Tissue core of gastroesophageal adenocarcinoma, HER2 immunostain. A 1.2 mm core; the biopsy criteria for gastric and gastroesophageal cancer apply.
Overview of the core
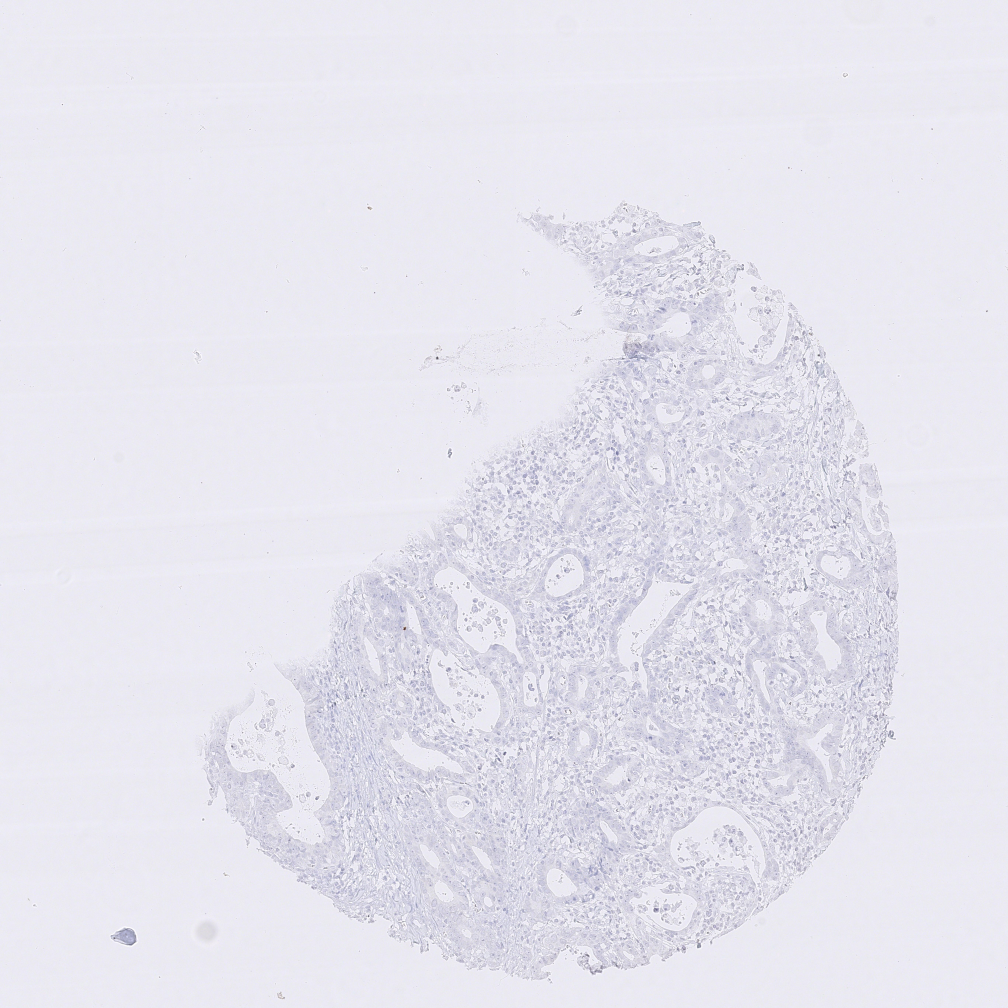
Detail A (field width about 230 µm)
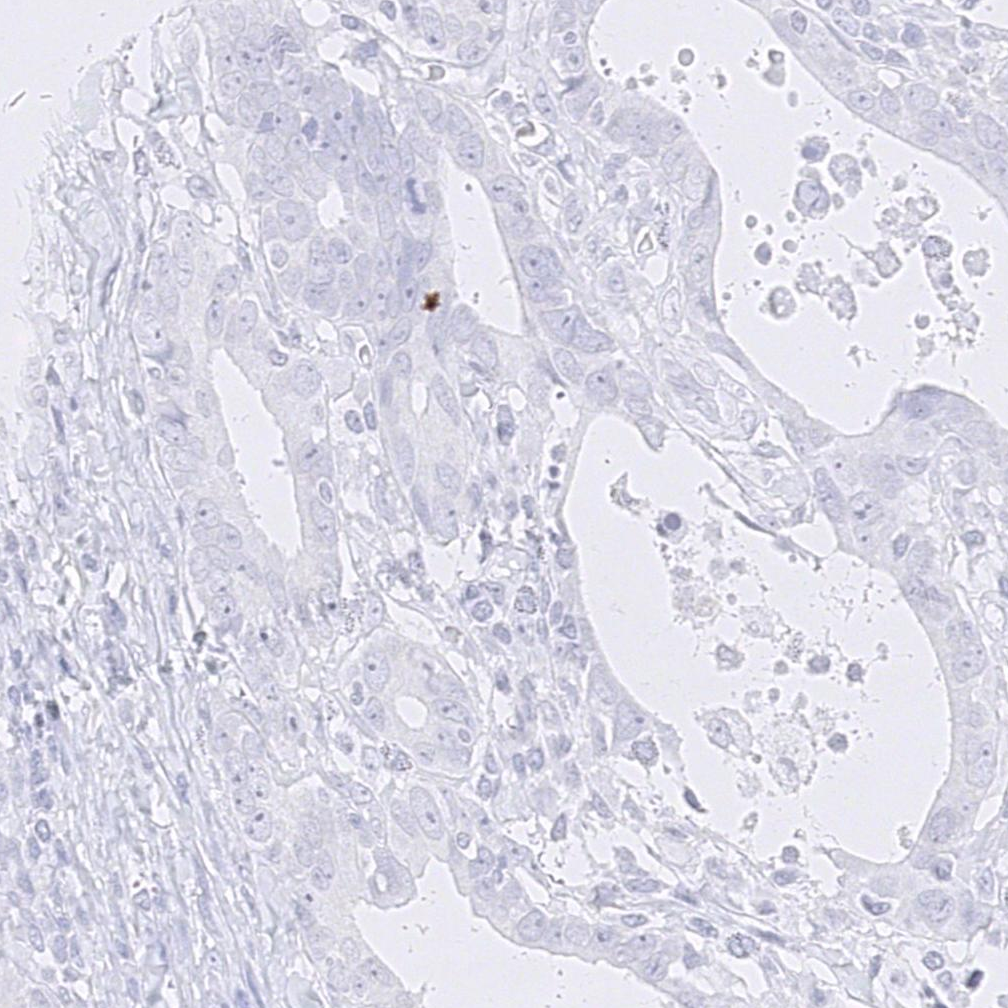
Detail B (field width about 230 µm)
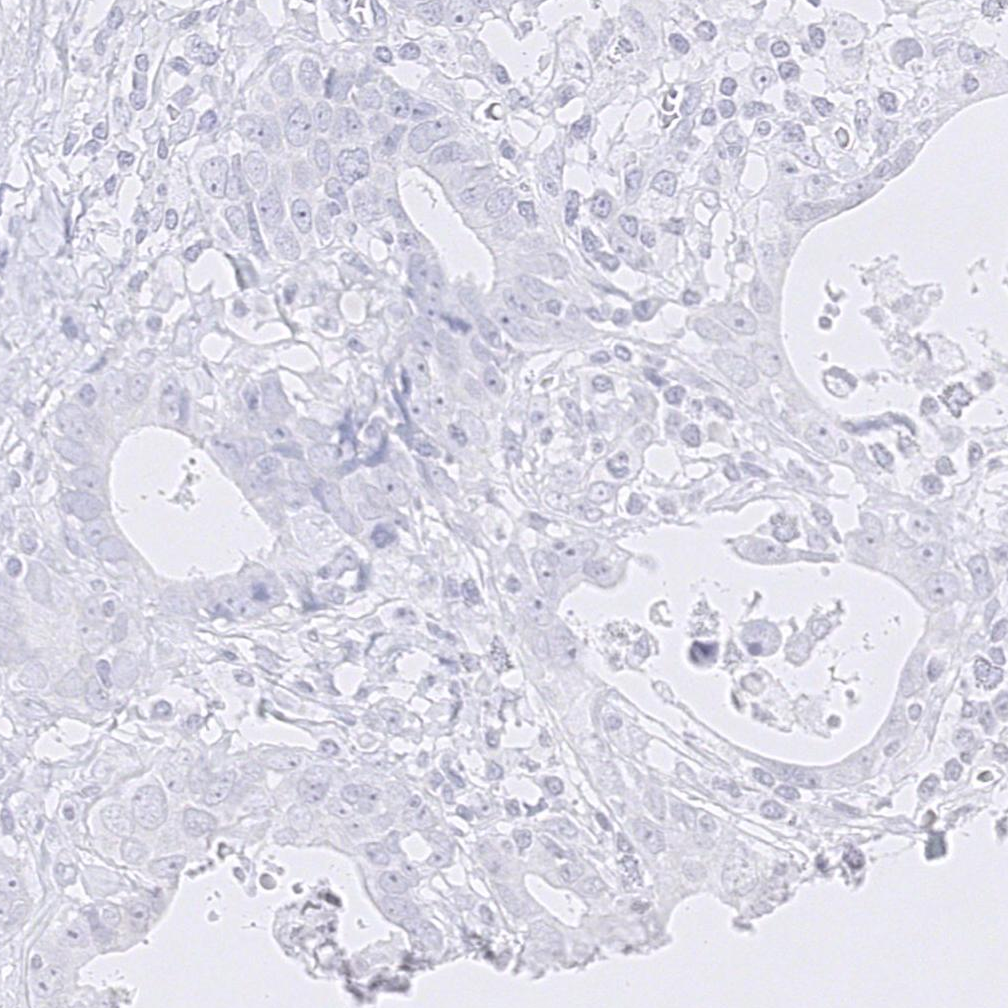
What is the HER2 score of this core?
Negative for HER2 by immunohistochemistry (score 0).